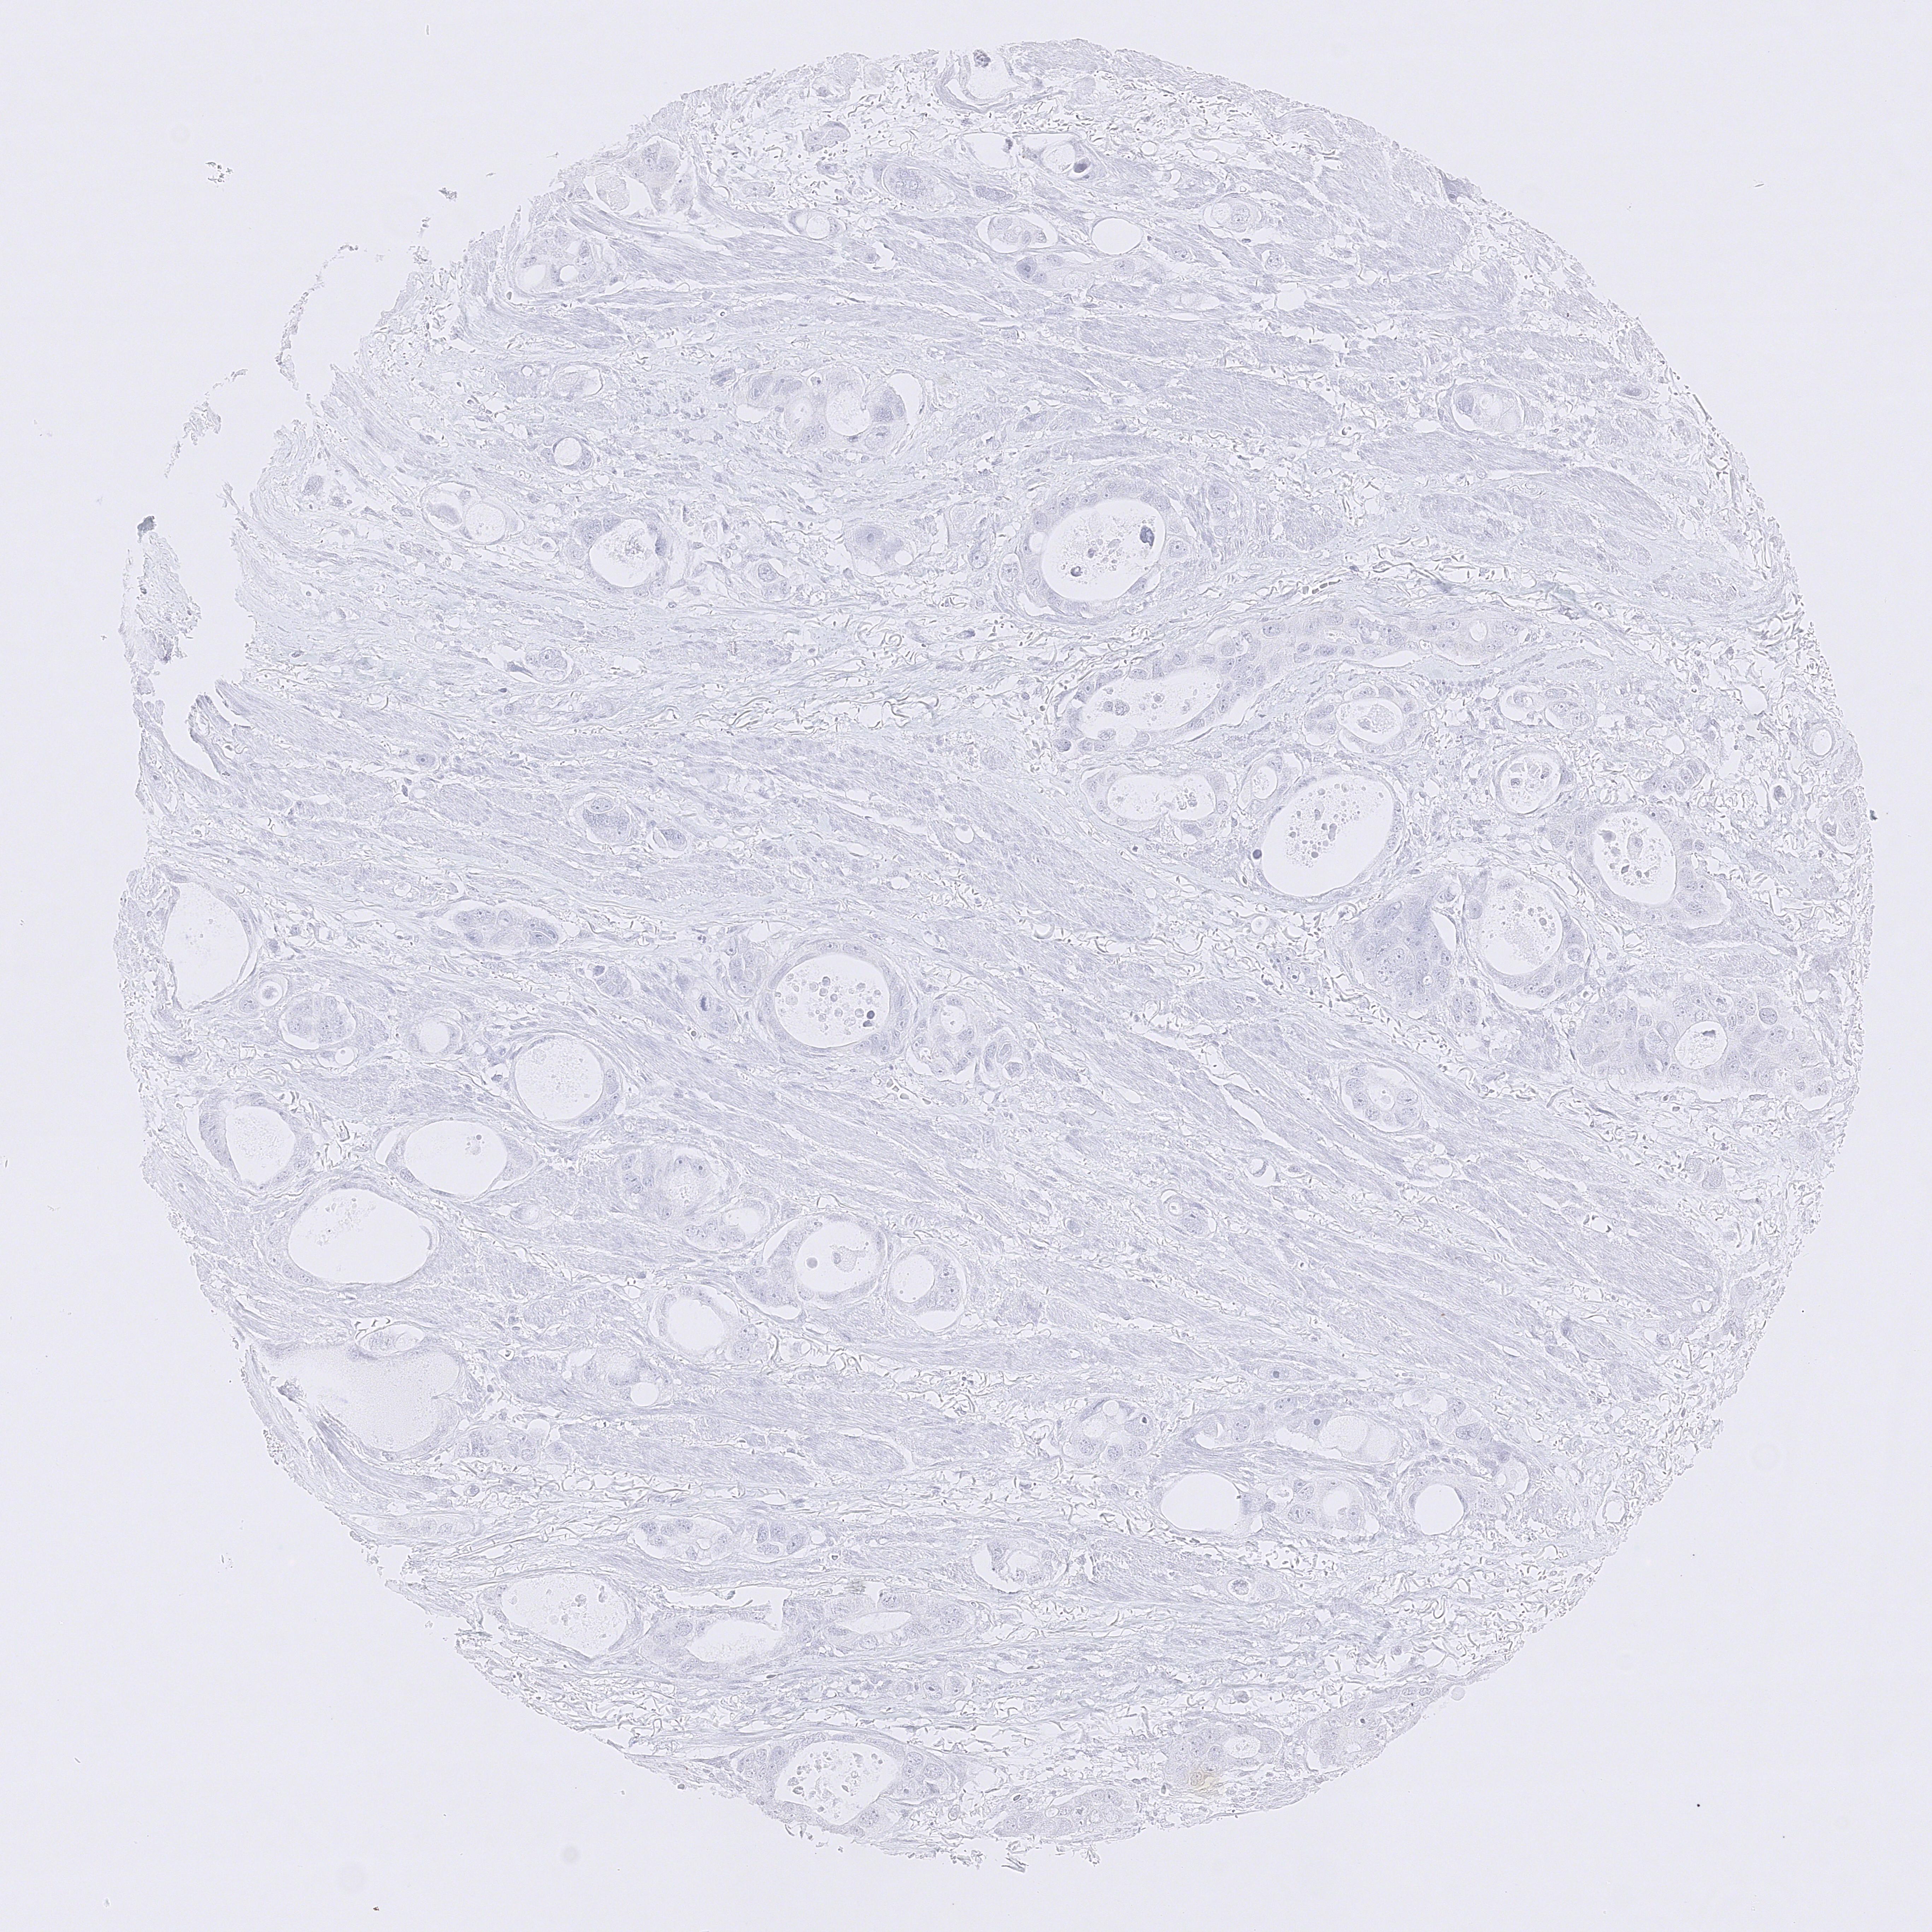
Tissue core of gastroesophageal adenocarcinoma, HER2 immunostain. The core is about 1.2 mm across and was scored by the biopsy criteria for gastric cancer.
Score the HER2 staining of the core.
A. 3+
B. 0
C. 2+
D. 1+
B. 0